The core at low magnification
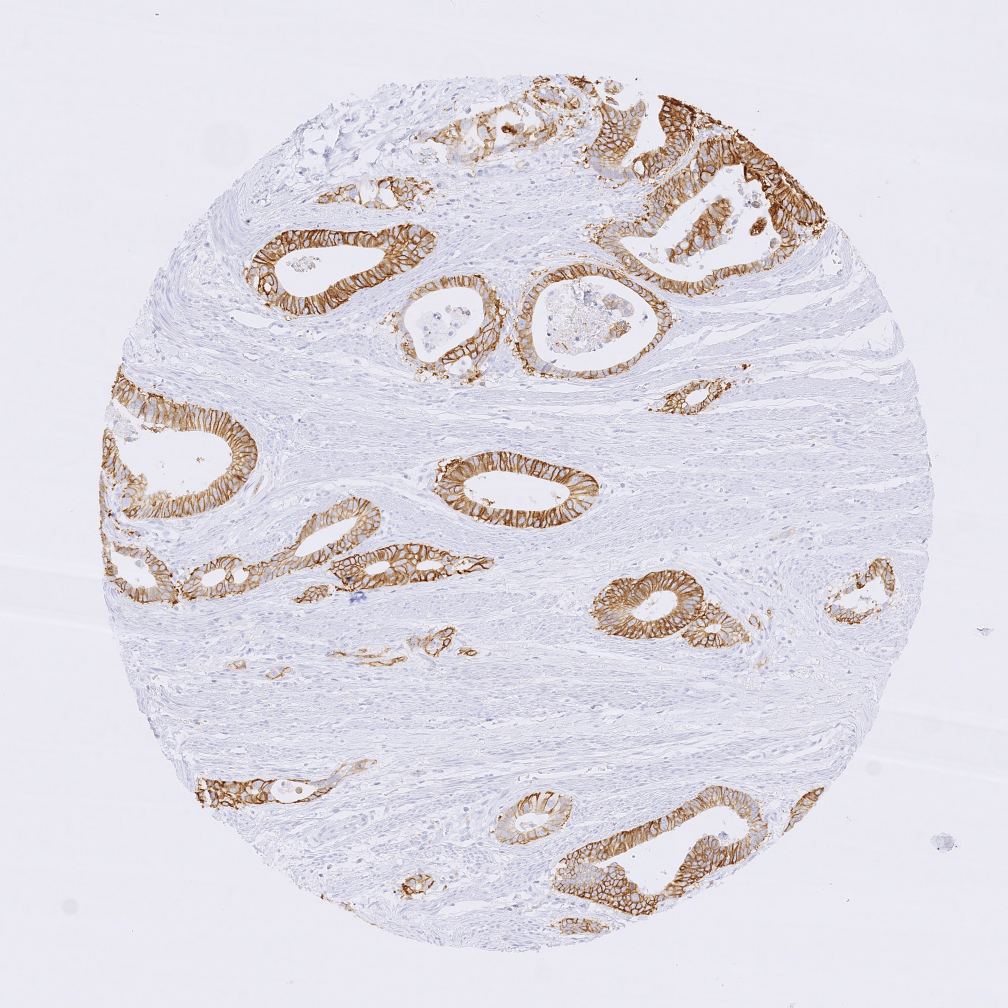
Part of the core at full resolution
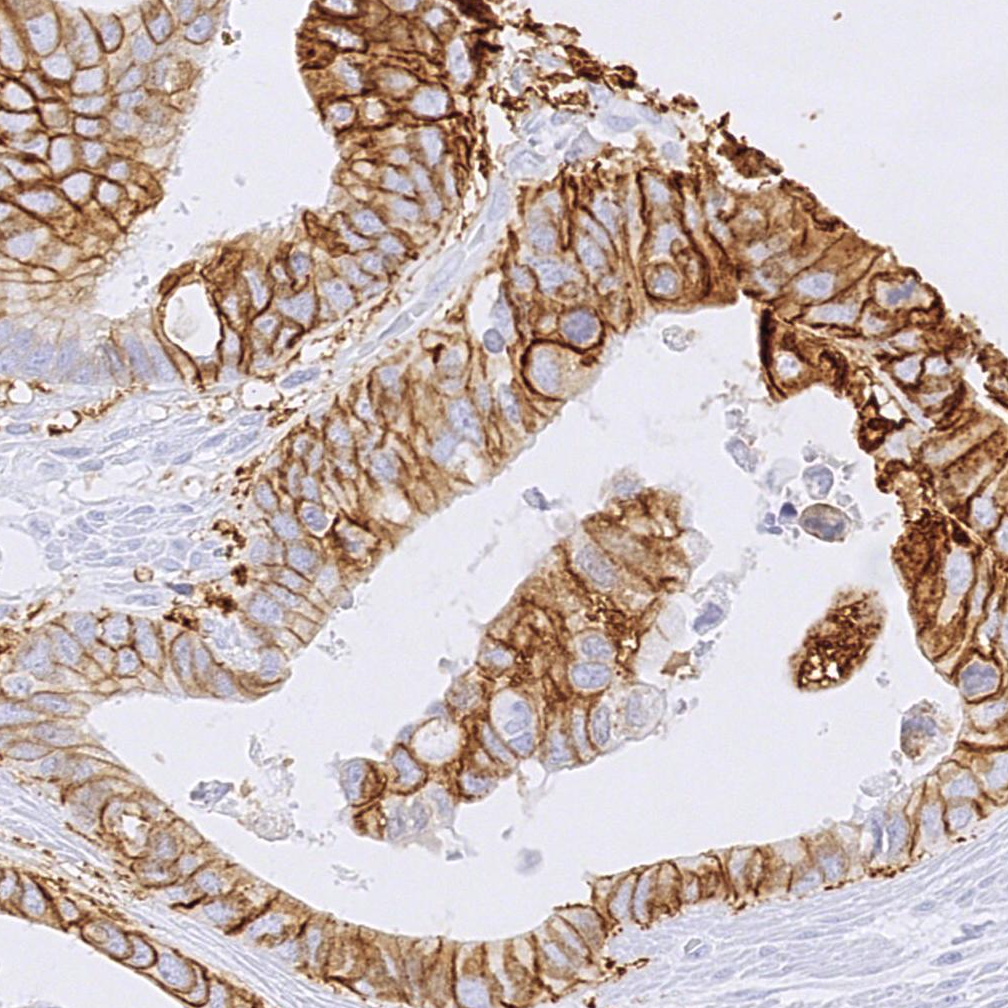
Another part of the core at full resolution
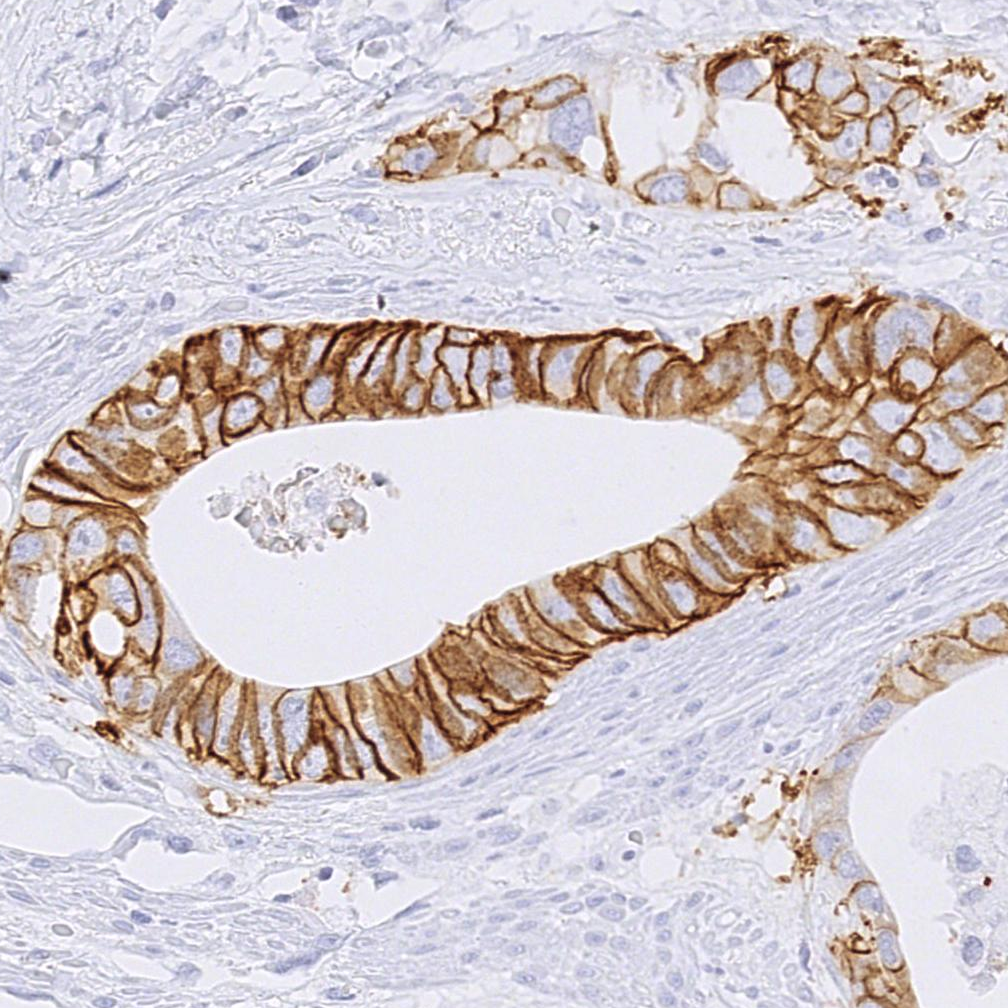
HER2 immunohistochemistry of a gastroesophageal adenocarcinoma, tissue microarray core.
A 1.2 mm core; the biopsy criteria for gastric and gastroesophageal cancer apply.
HER2 score: 3+
Interpretation: positive